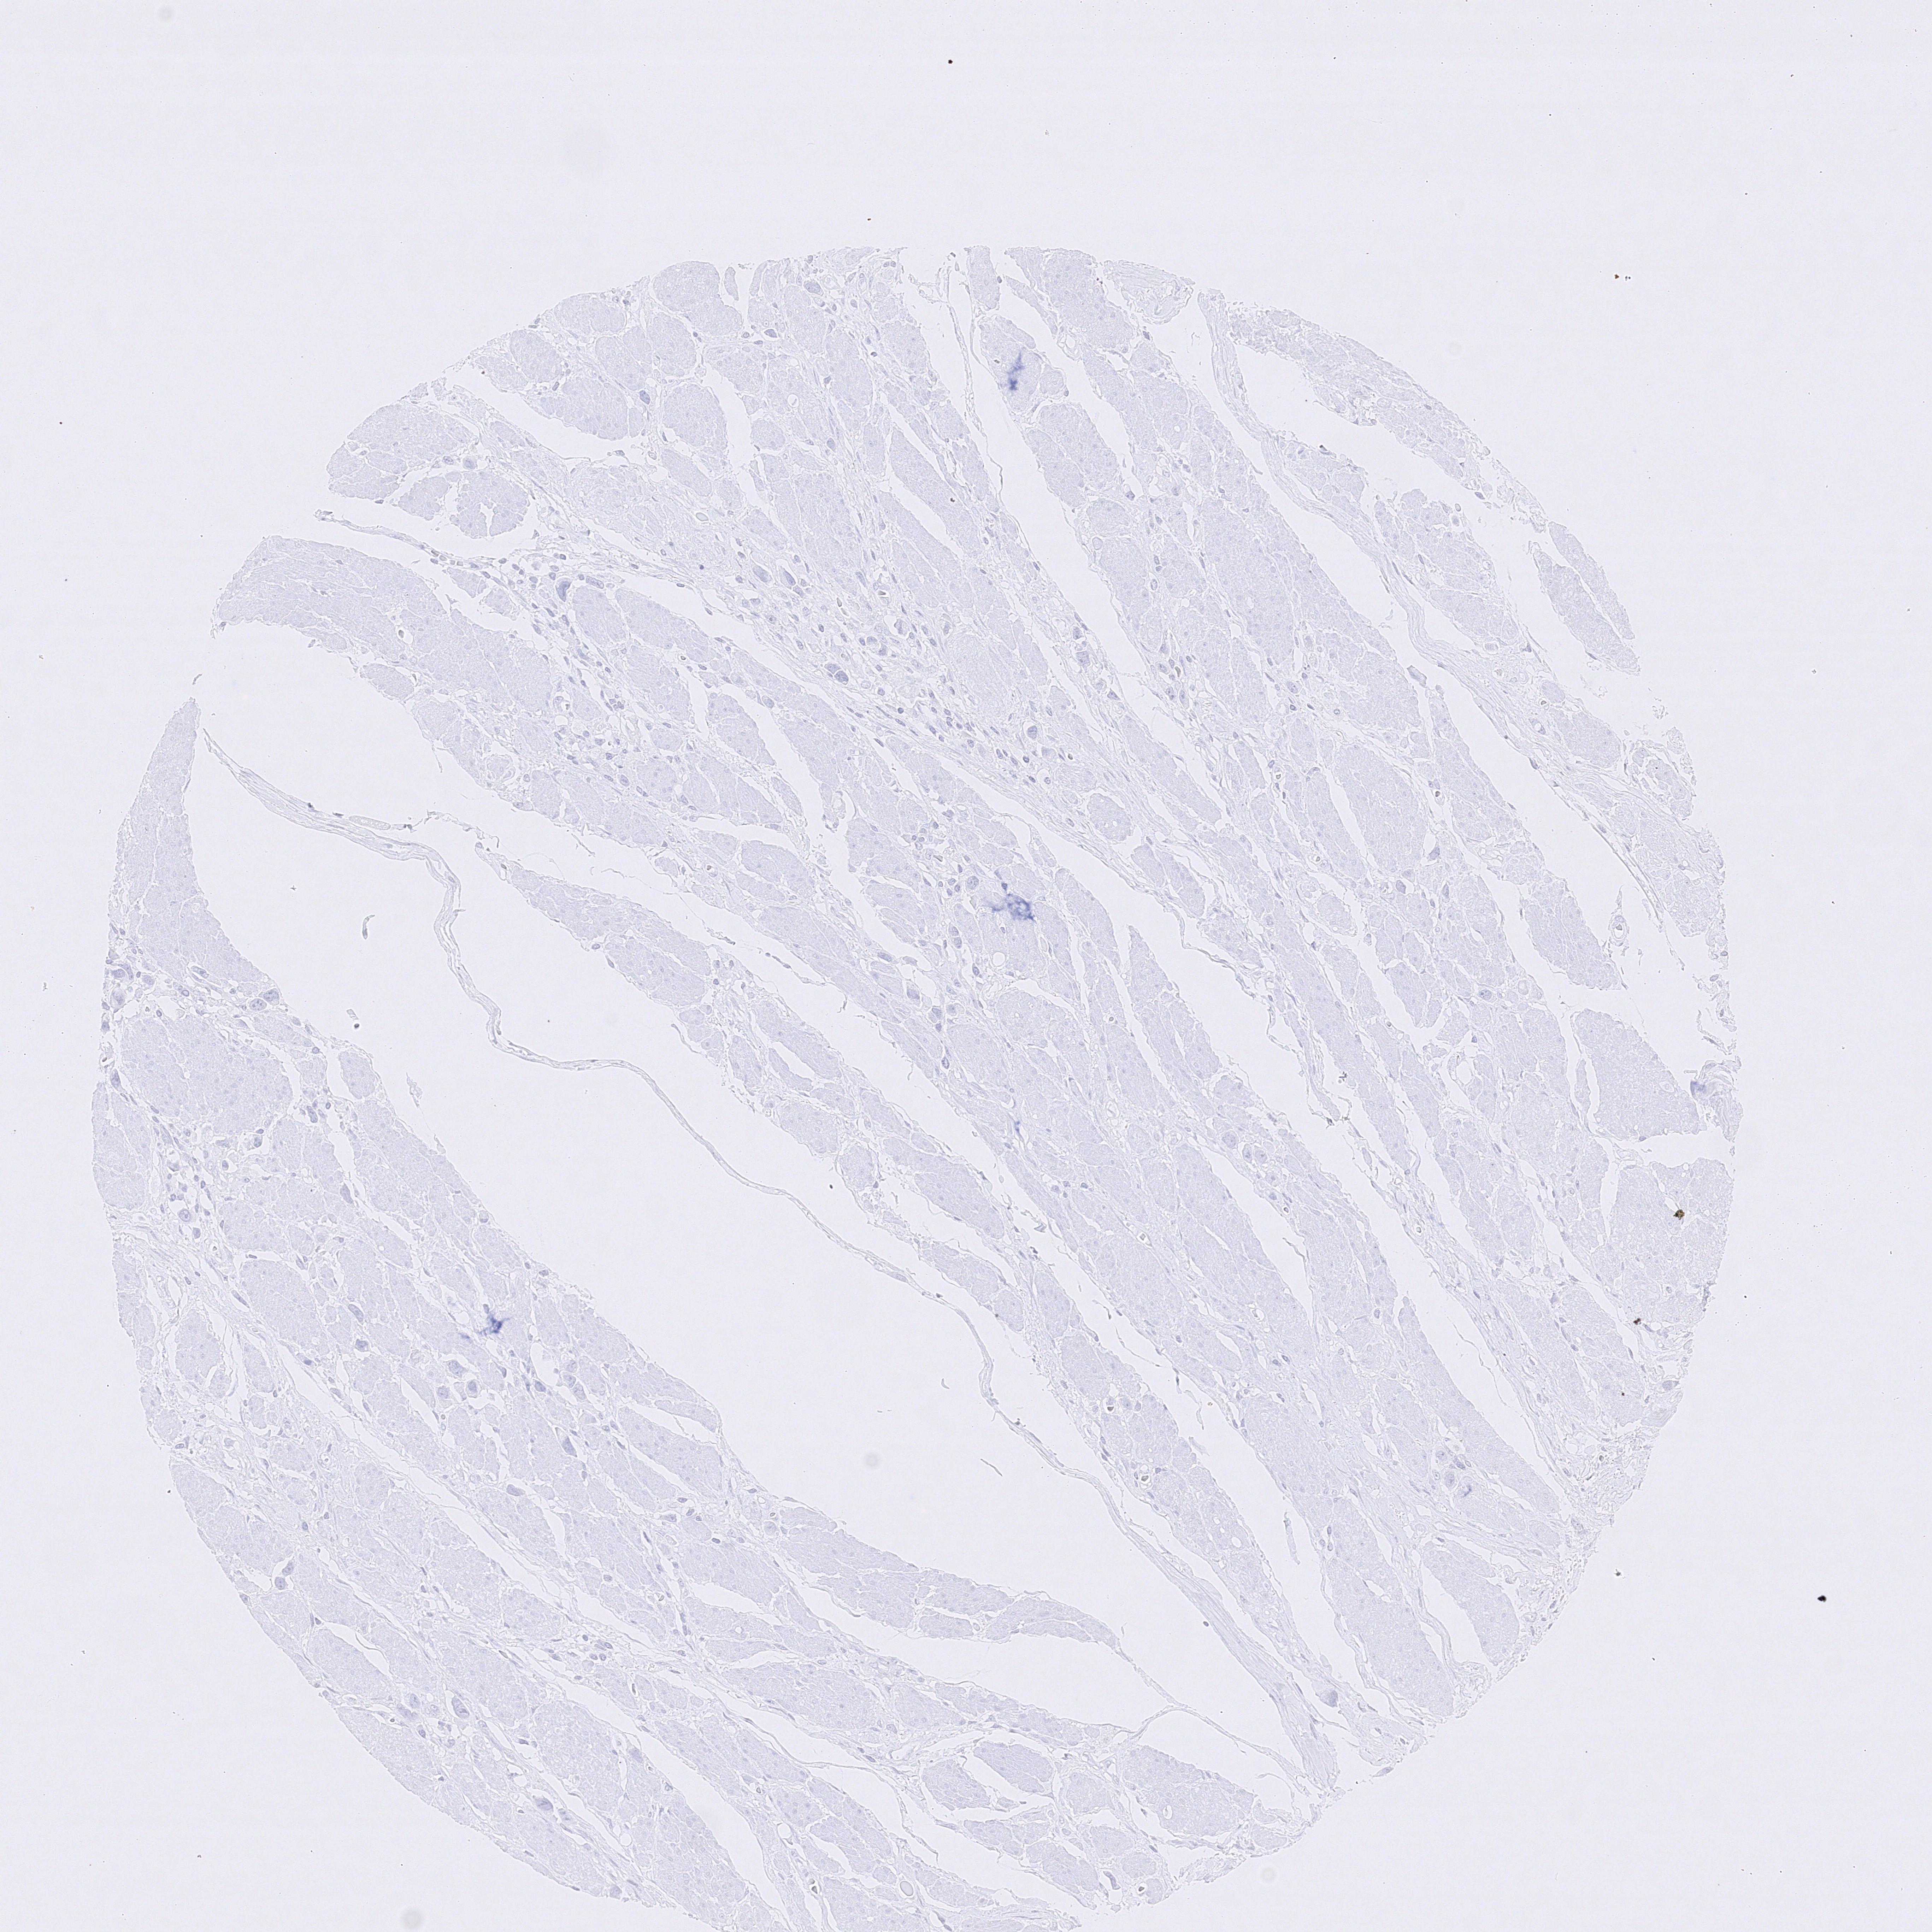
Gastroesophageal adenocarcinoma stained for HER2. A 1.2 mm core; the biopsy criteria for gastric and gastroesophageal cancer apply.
HER2 score: 0
Interpretation: negative